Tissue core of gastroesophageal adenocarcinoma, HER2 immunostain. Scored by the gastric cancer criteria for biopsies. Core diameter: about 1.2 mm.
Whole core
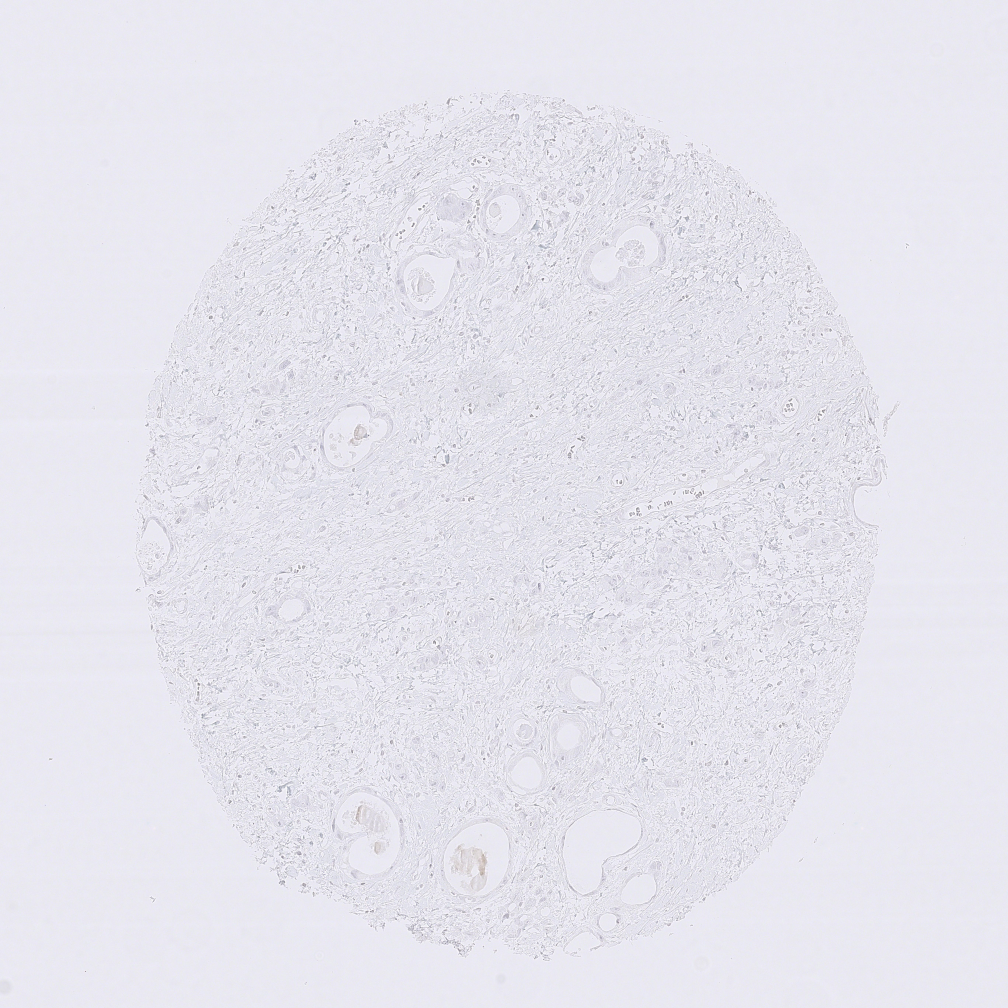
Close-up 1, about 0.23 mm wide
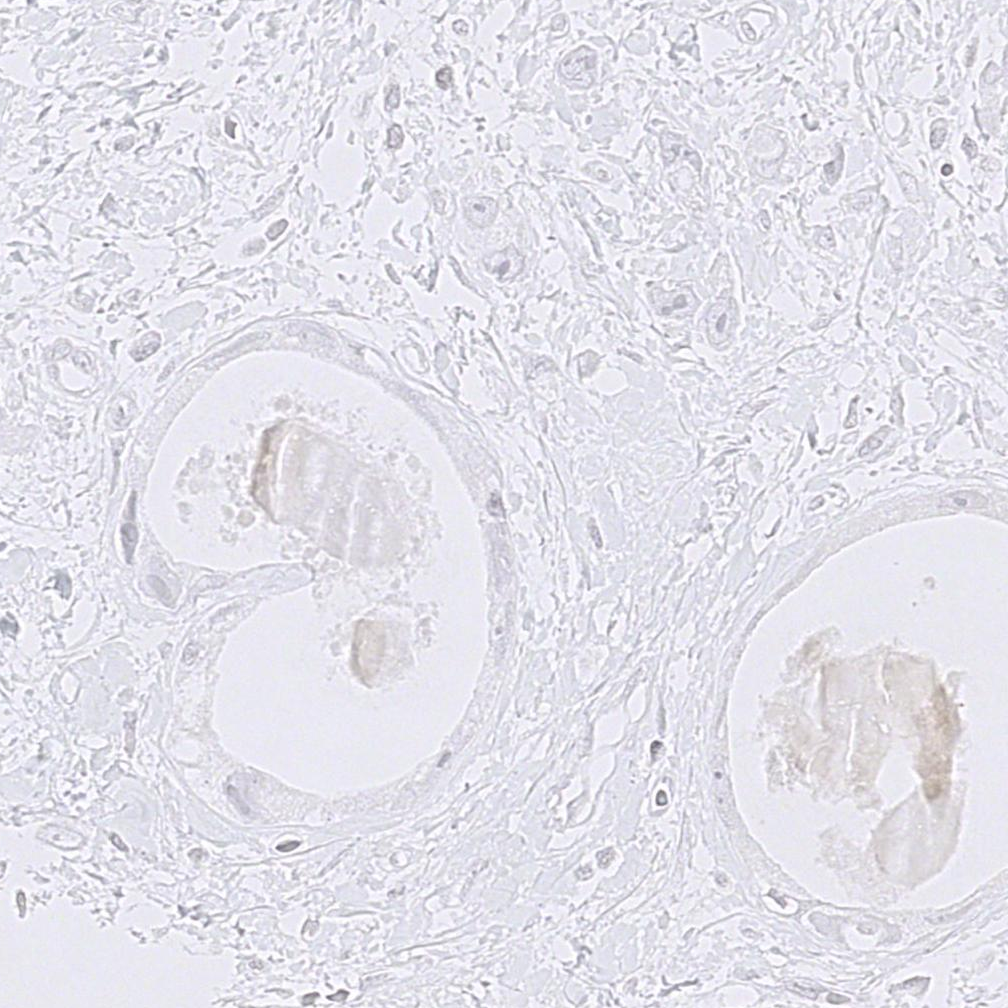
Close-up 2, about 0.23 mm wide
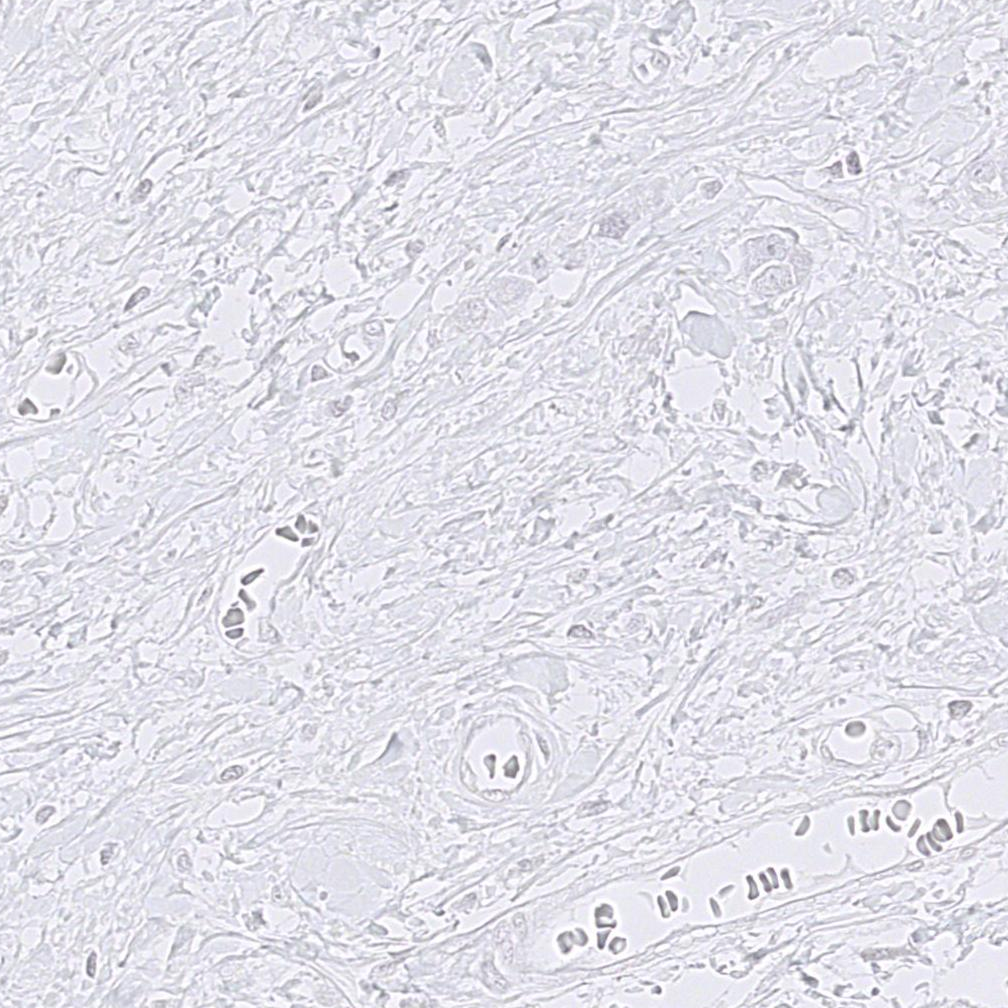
IHC score: 0
Interpretation: negative